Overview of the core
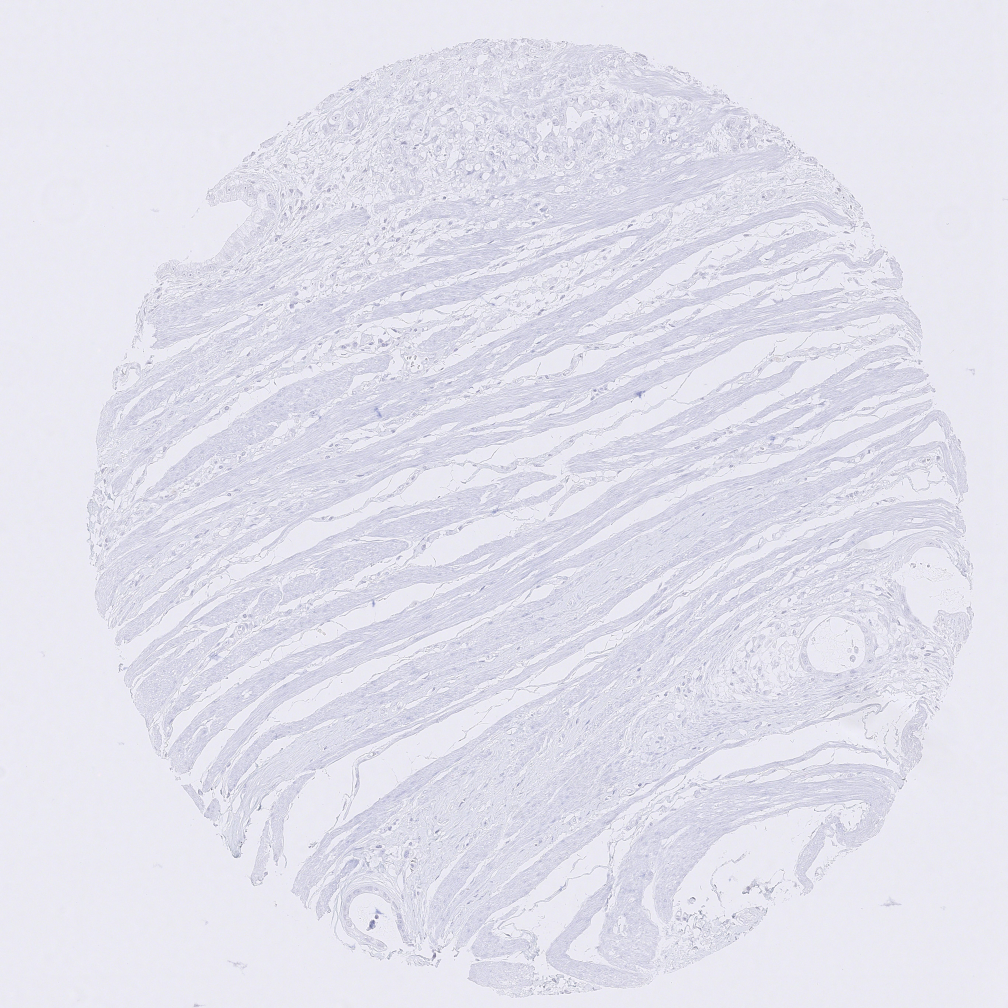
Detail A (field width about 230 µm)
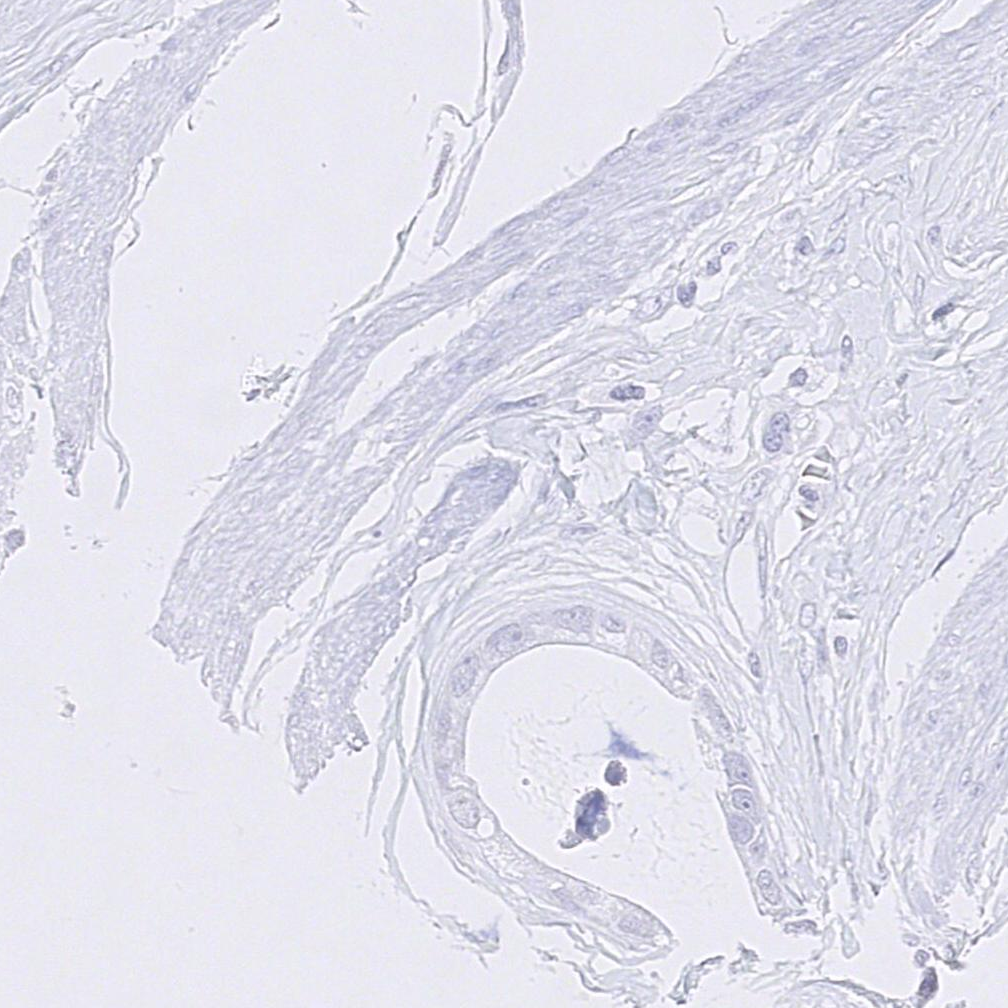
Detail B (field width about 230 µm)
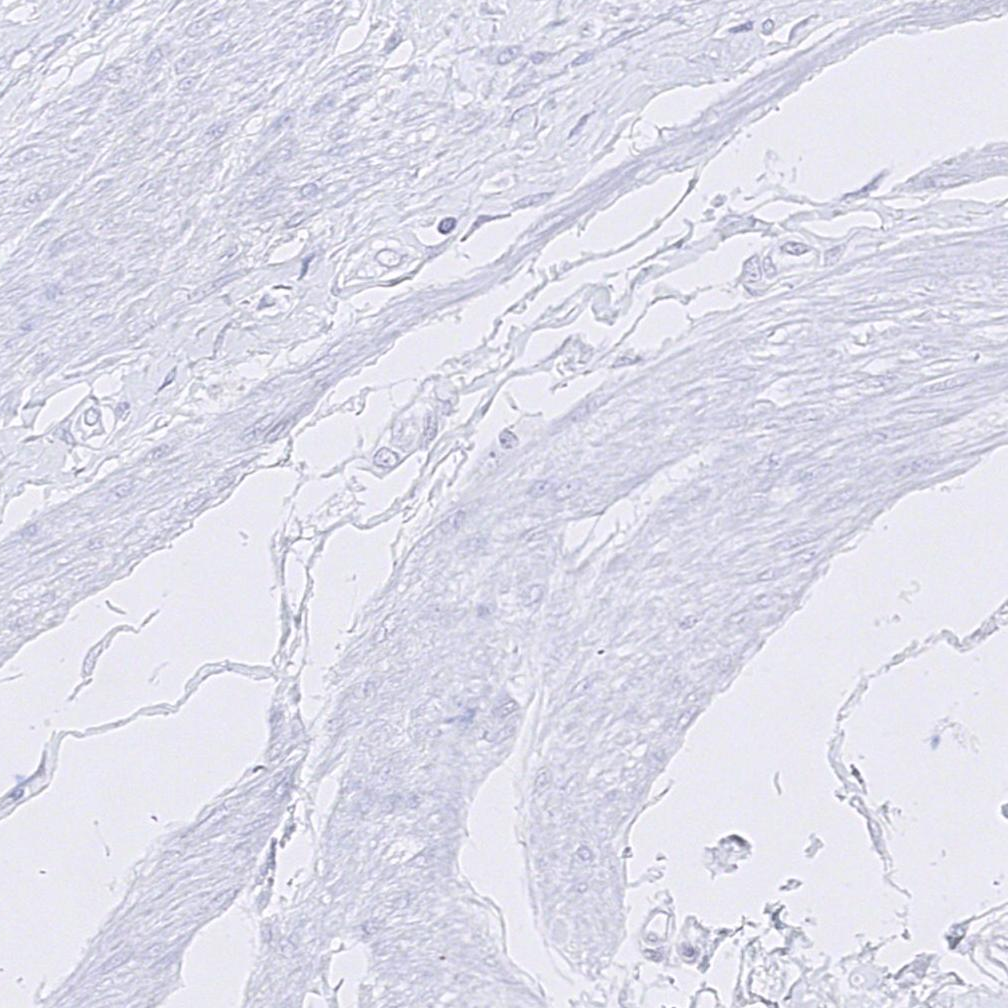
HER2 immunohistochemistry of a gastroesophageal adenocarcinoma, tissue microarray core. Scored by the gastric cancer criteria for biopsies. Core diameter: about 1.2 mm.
HER2 score: 0
Interpretation: negative